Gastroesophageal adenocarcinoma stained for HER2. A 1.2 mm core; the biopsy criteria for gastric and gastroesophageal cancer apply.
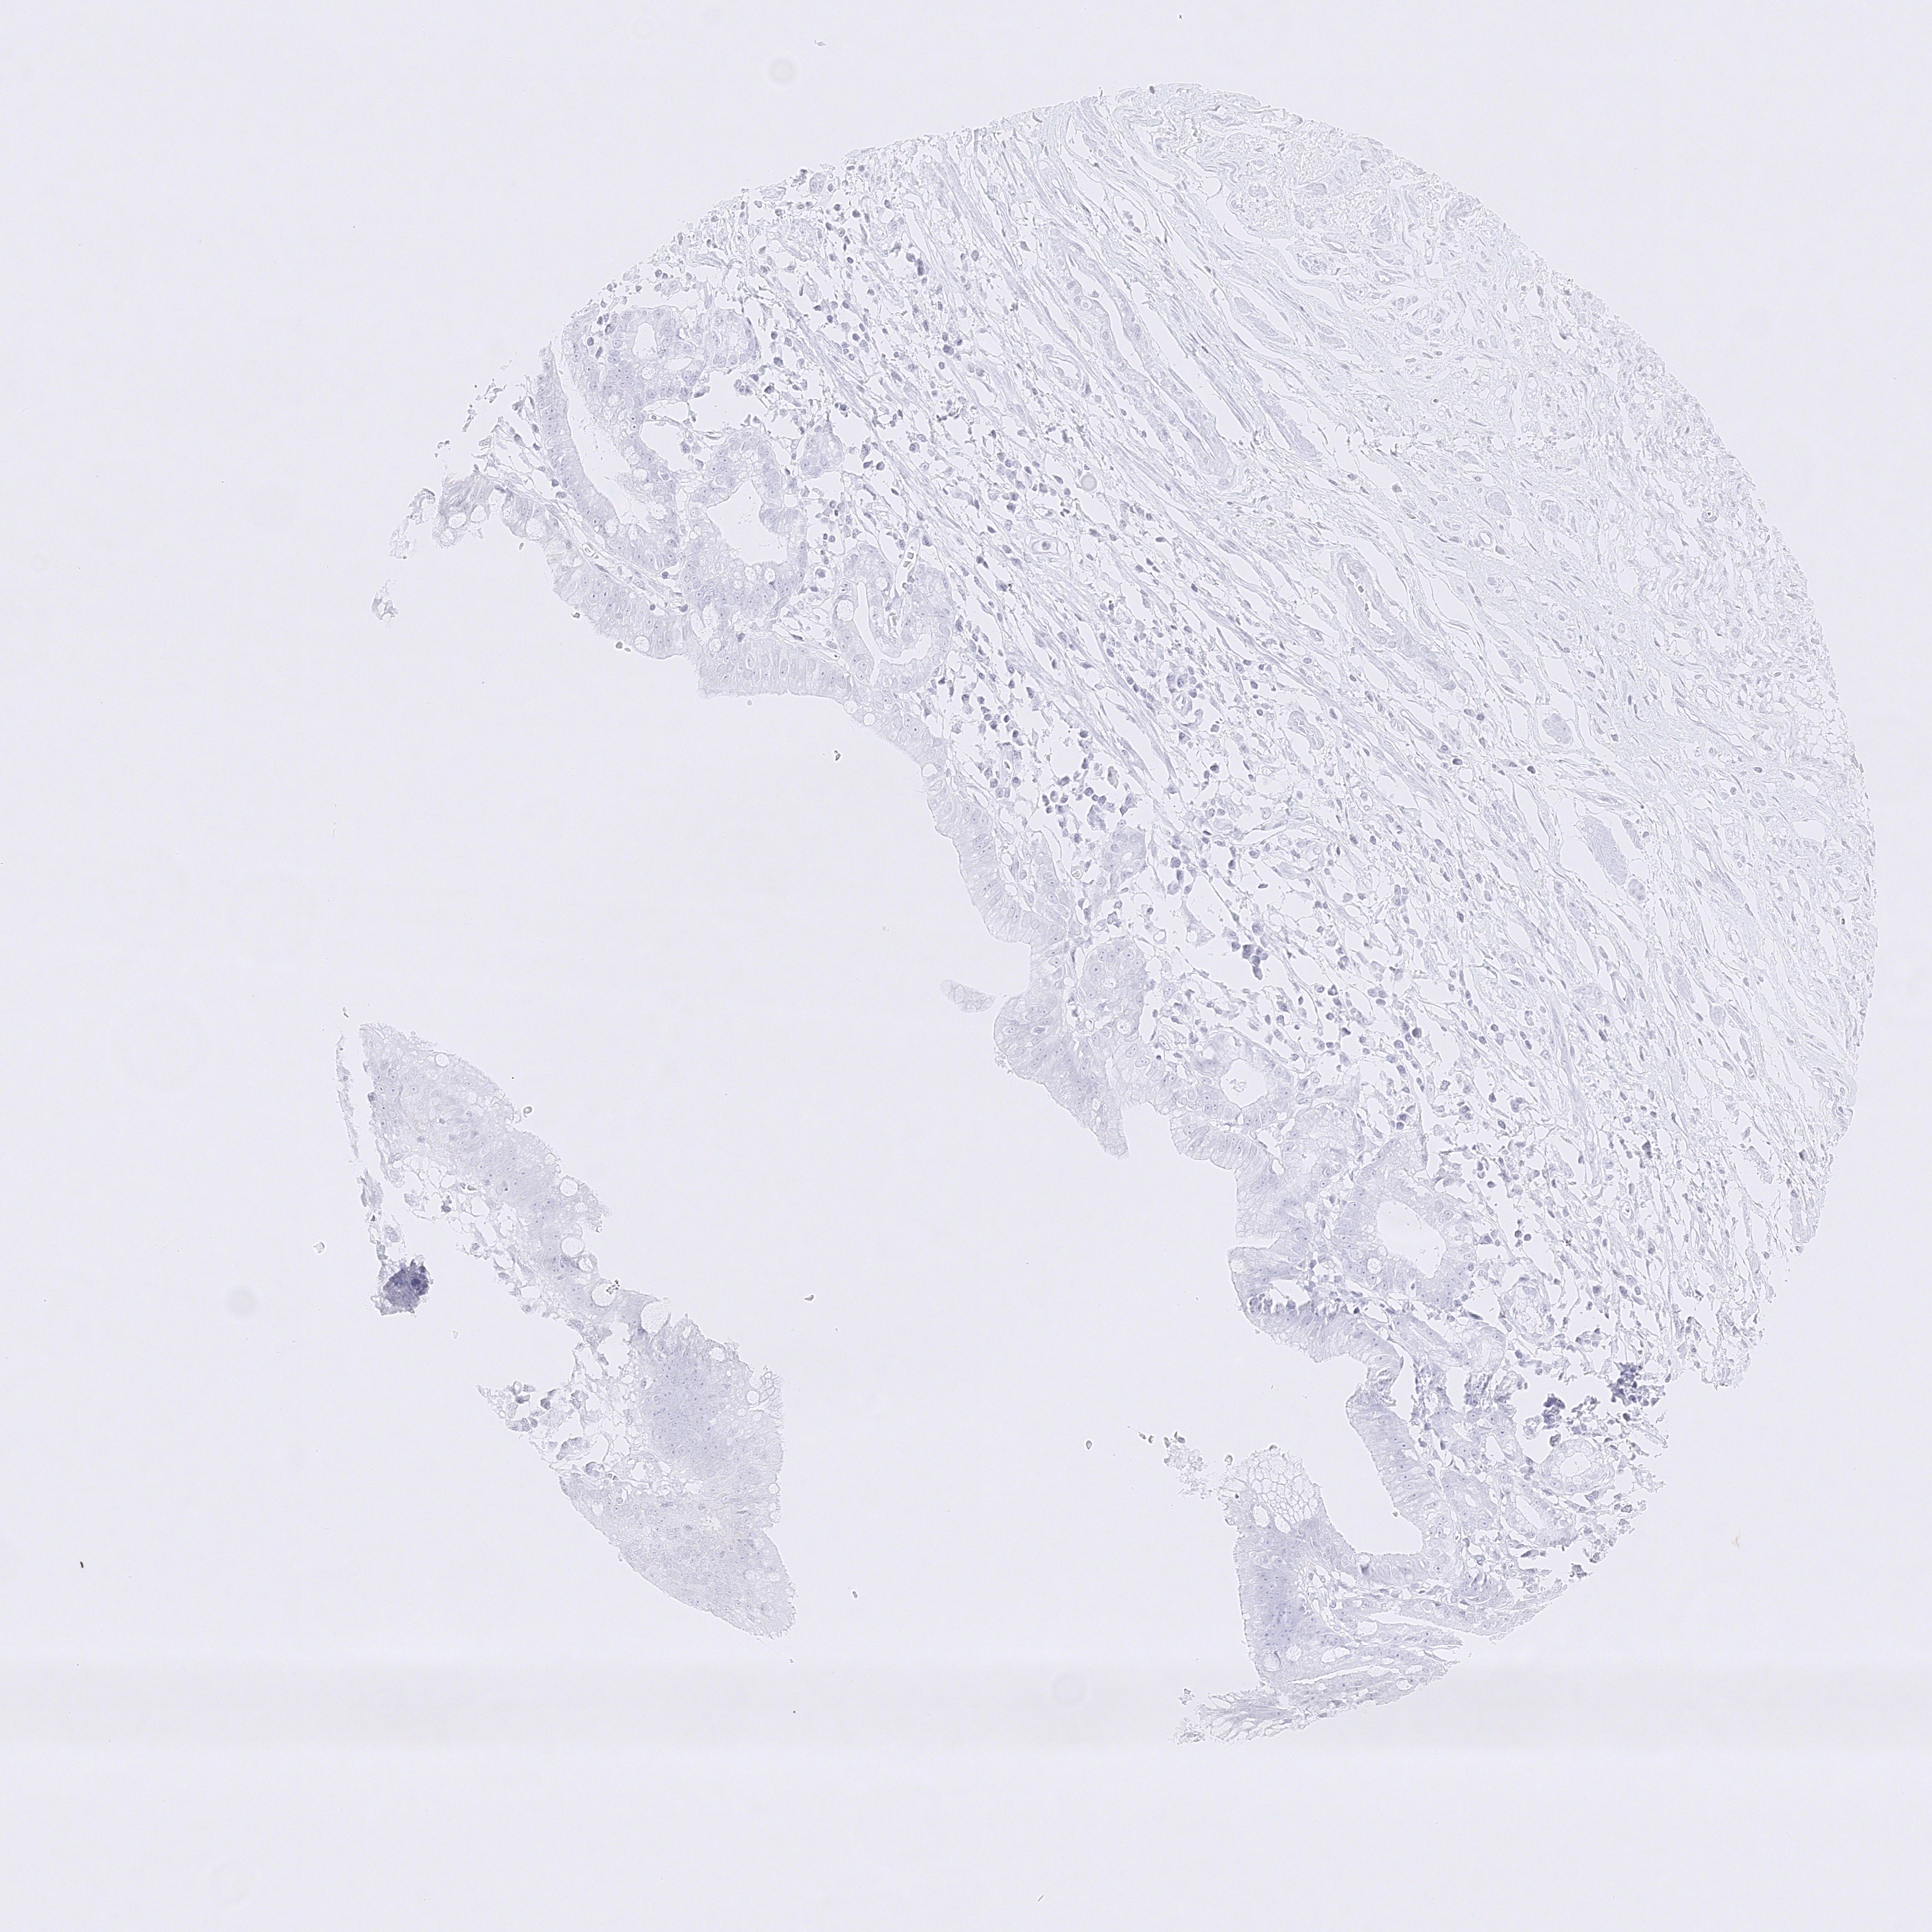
Negative for HER2 by immunohistochemistry (score 0).